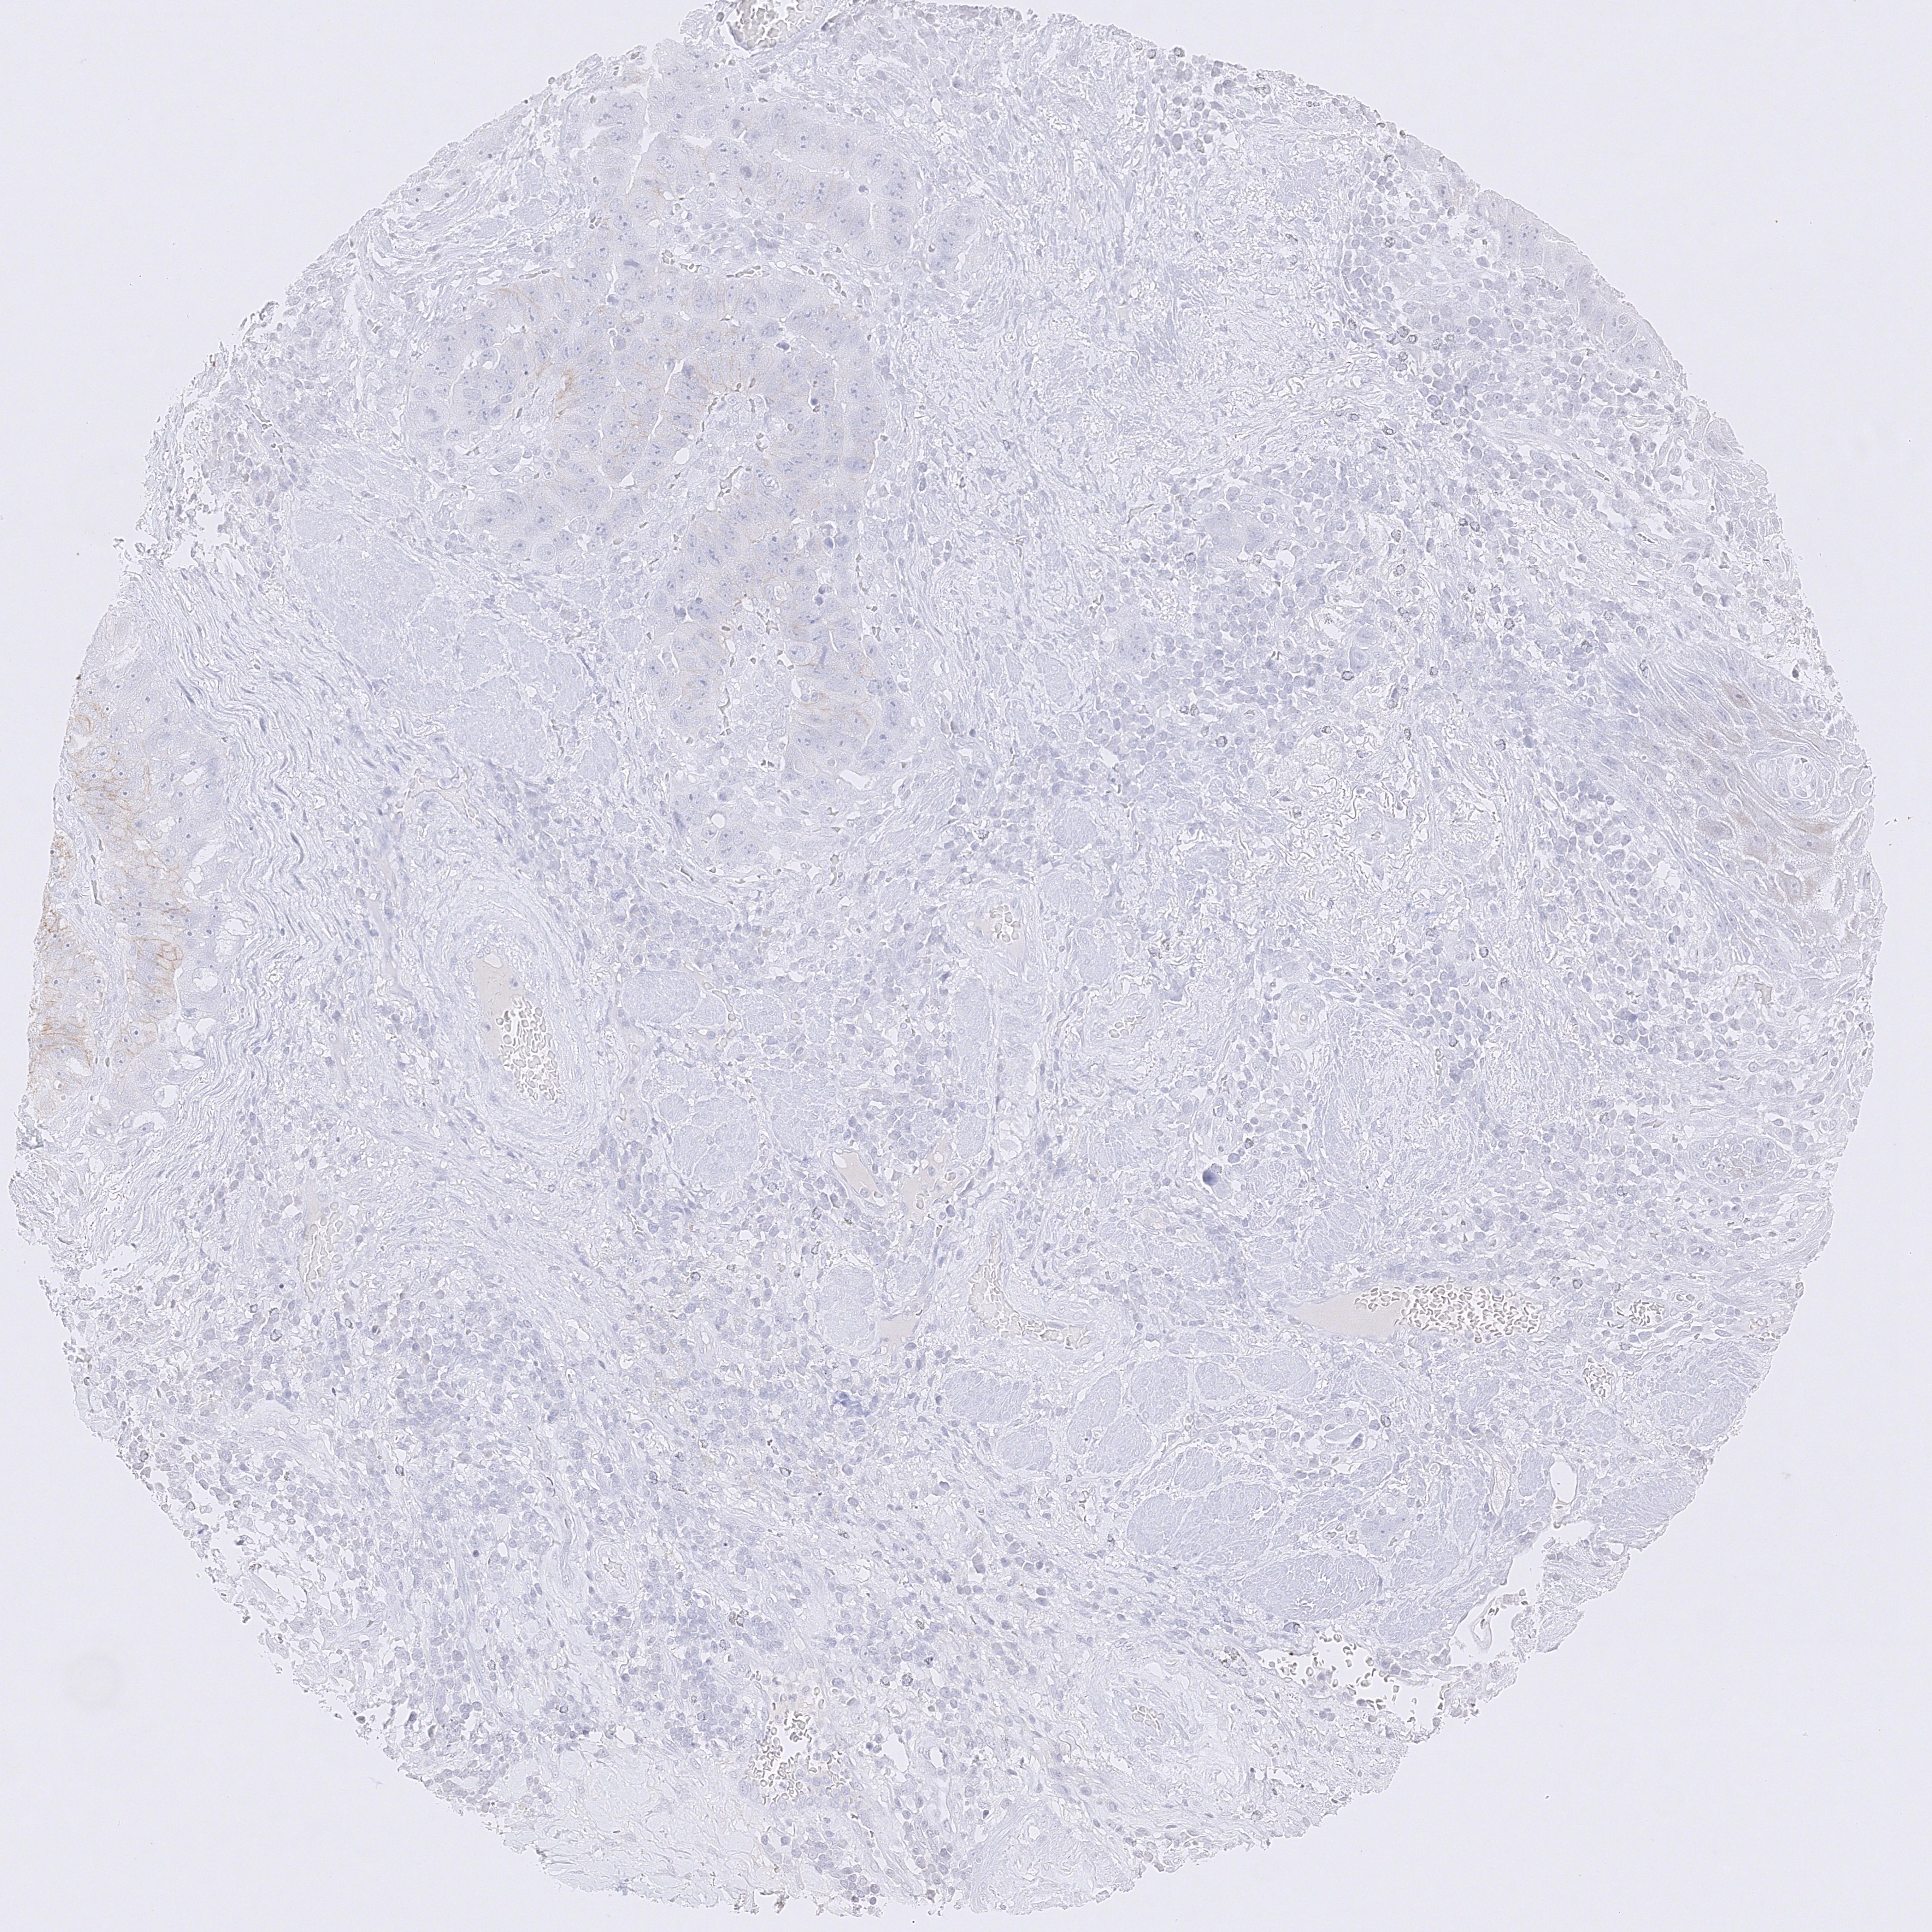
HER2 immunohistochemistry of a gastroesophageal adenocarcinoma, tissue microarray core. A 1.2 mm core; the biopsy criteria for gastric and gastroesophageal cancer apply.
HER2 score: 0
Interpretation: negative